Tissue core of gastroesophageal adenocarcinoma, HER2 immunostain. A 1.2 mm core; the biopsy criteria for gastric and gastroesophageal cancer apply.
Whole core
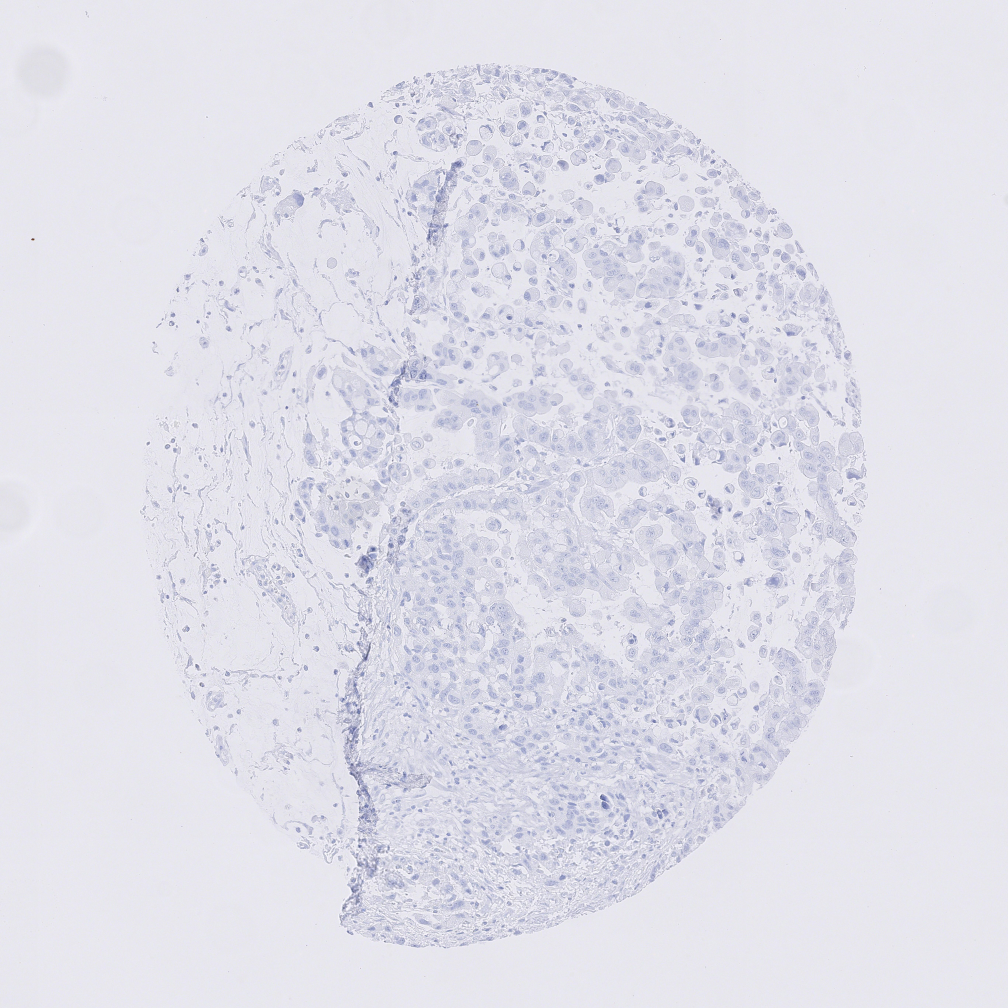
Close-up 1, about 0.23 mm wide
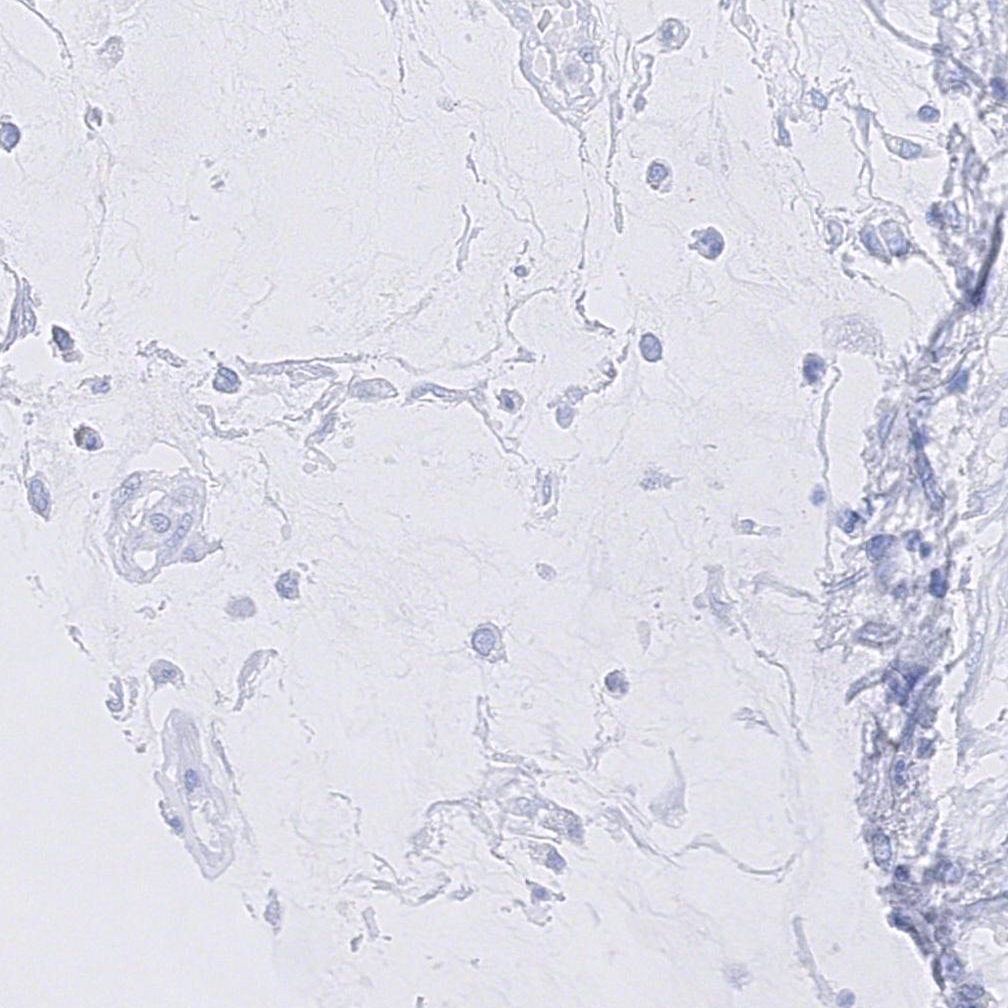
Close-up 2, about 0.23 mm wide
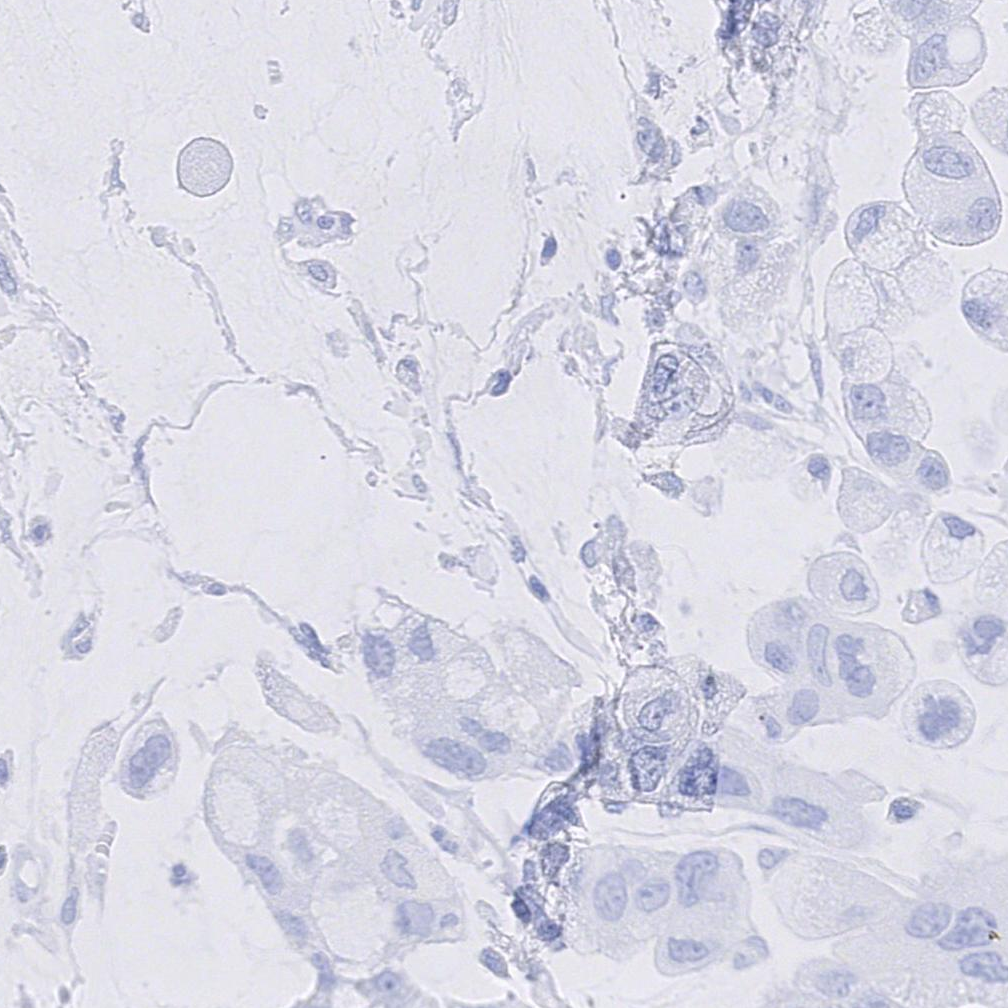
{"her2_ihc_score": "0", "interpretation": "negative"}